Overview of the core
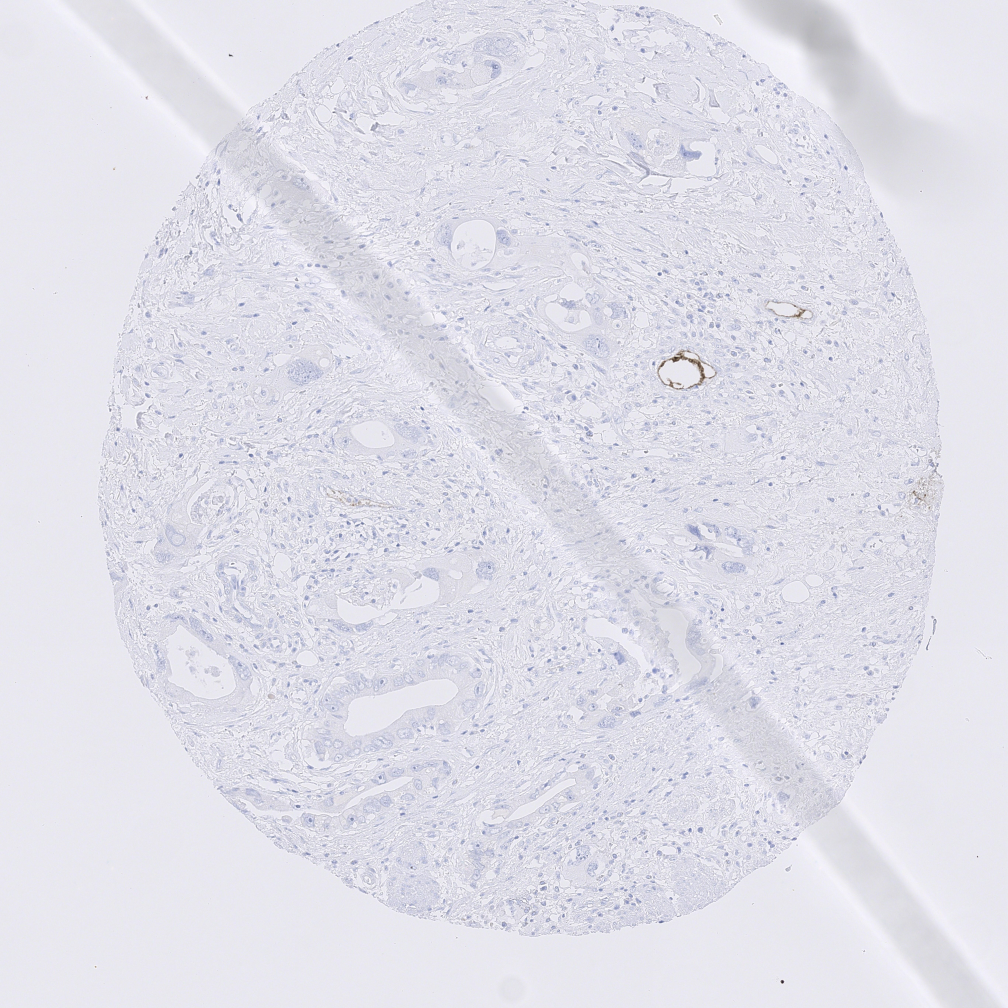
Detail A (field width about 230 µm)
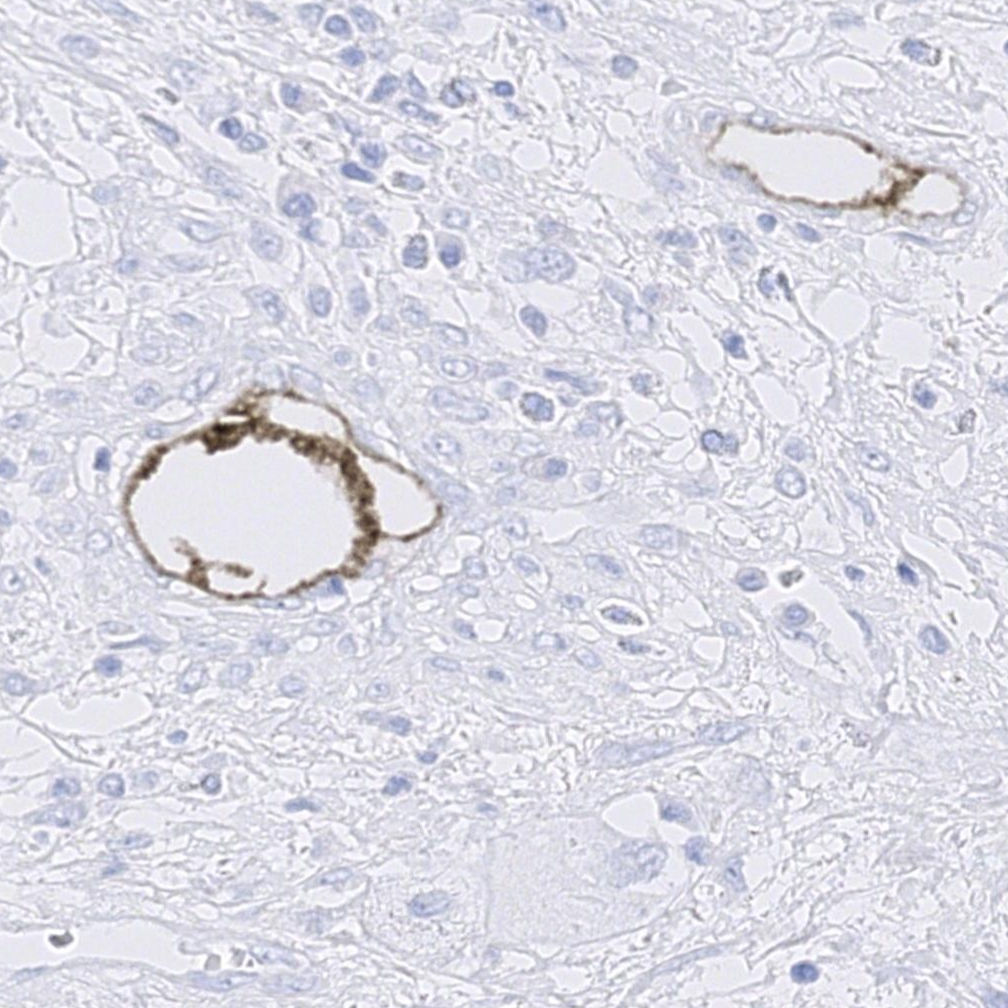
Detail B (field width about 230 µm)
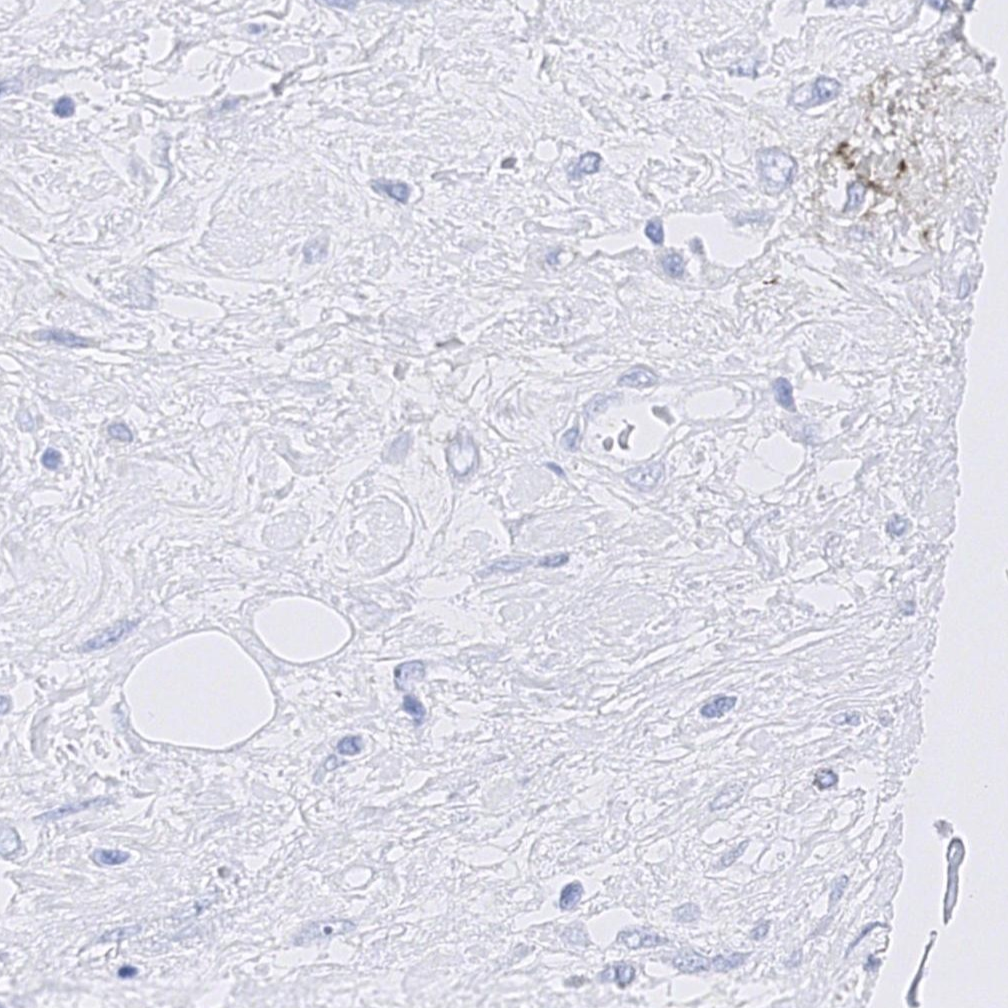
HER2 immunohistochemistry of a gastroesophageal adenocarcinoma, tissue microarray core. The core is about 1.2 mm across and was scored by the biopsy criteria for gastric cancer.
HER2 score: 0
Interpretation: negative